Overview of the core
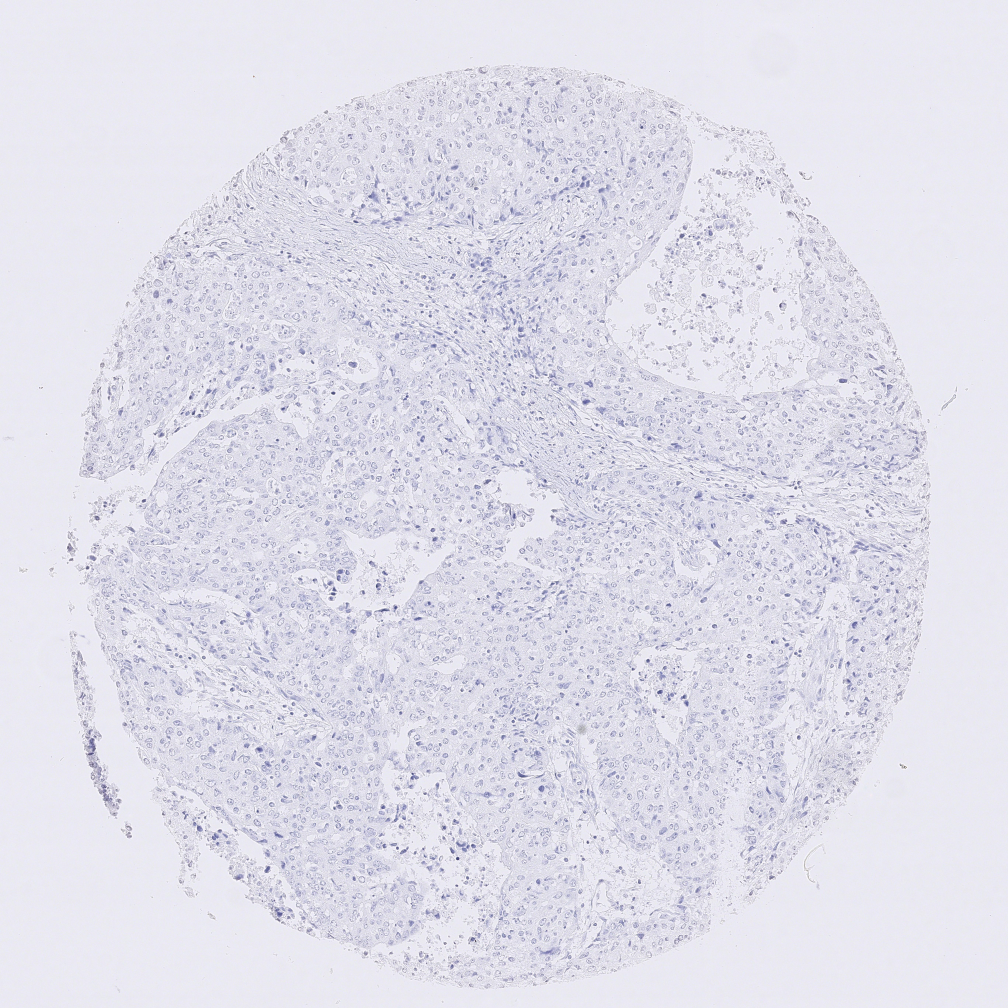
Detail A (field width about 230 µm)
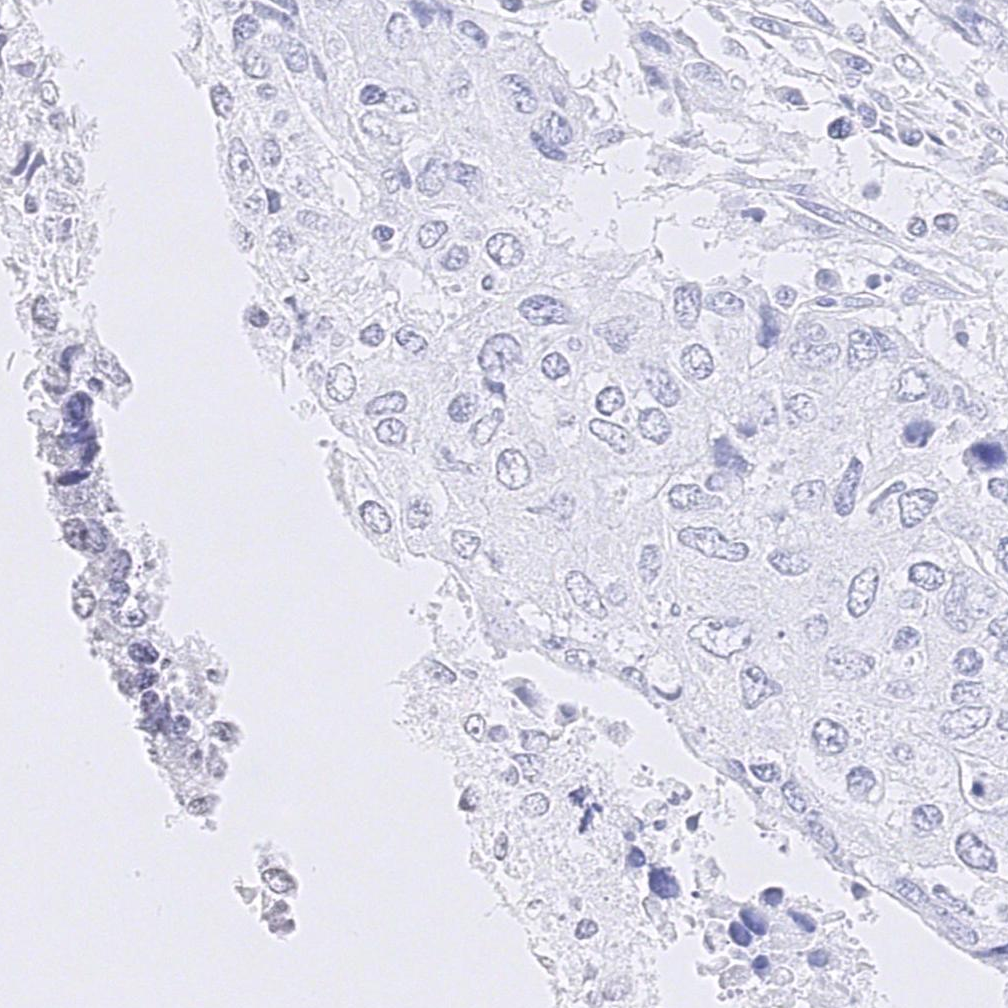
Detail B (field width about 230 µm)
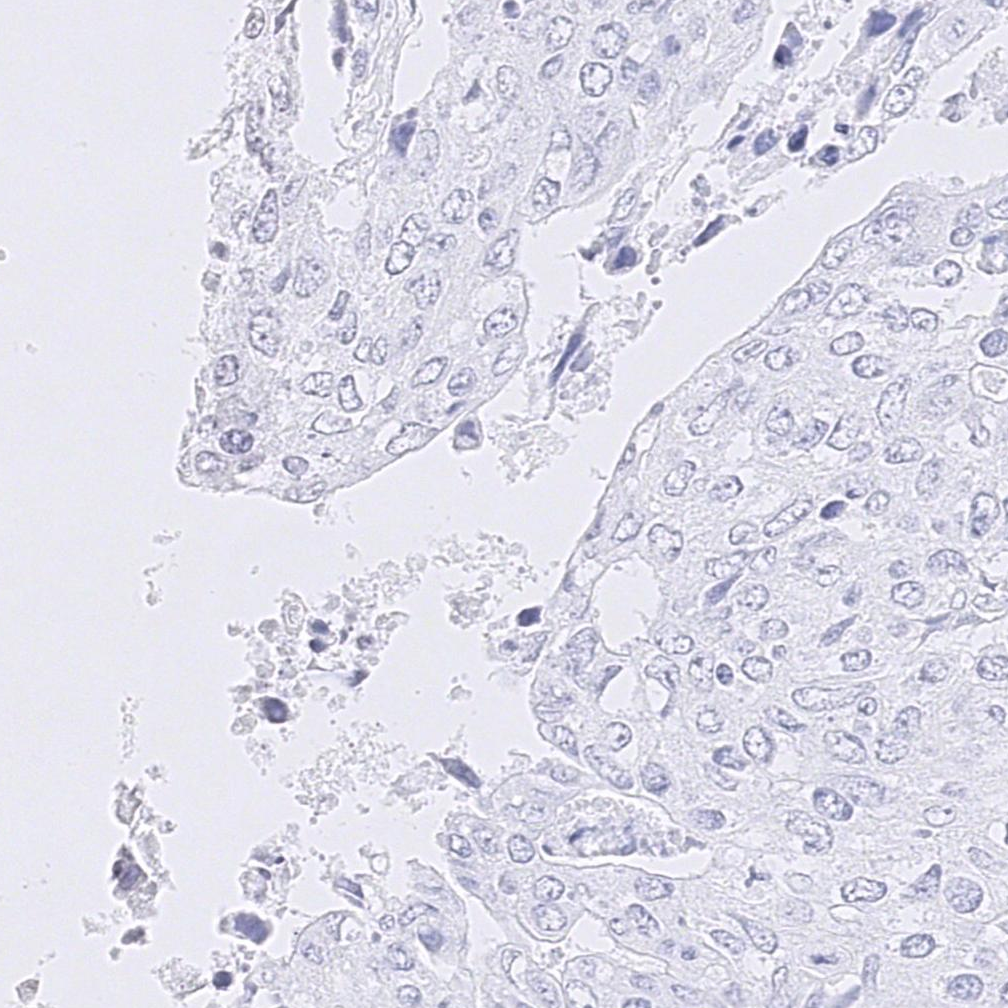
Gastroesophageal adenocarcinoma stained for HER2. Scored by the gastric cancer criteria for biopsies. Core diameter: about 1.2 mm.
HER2 score: 0 (negative).